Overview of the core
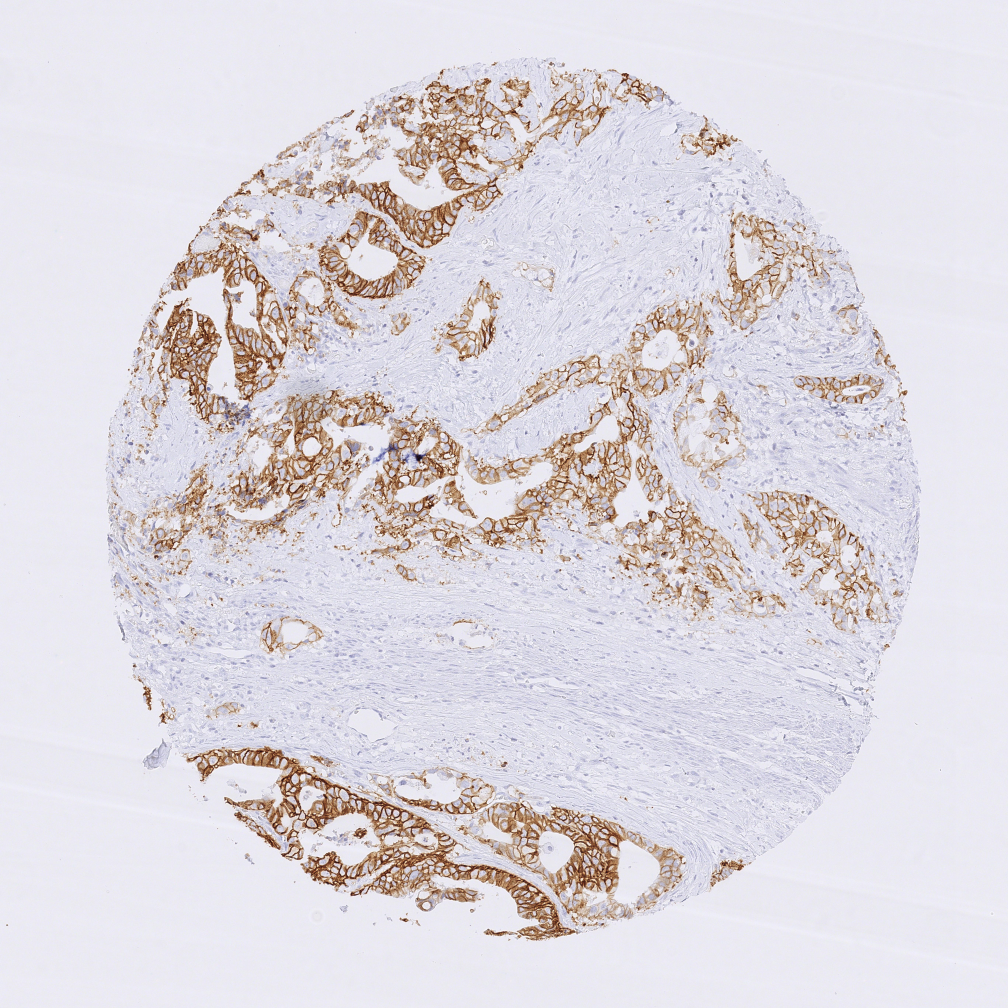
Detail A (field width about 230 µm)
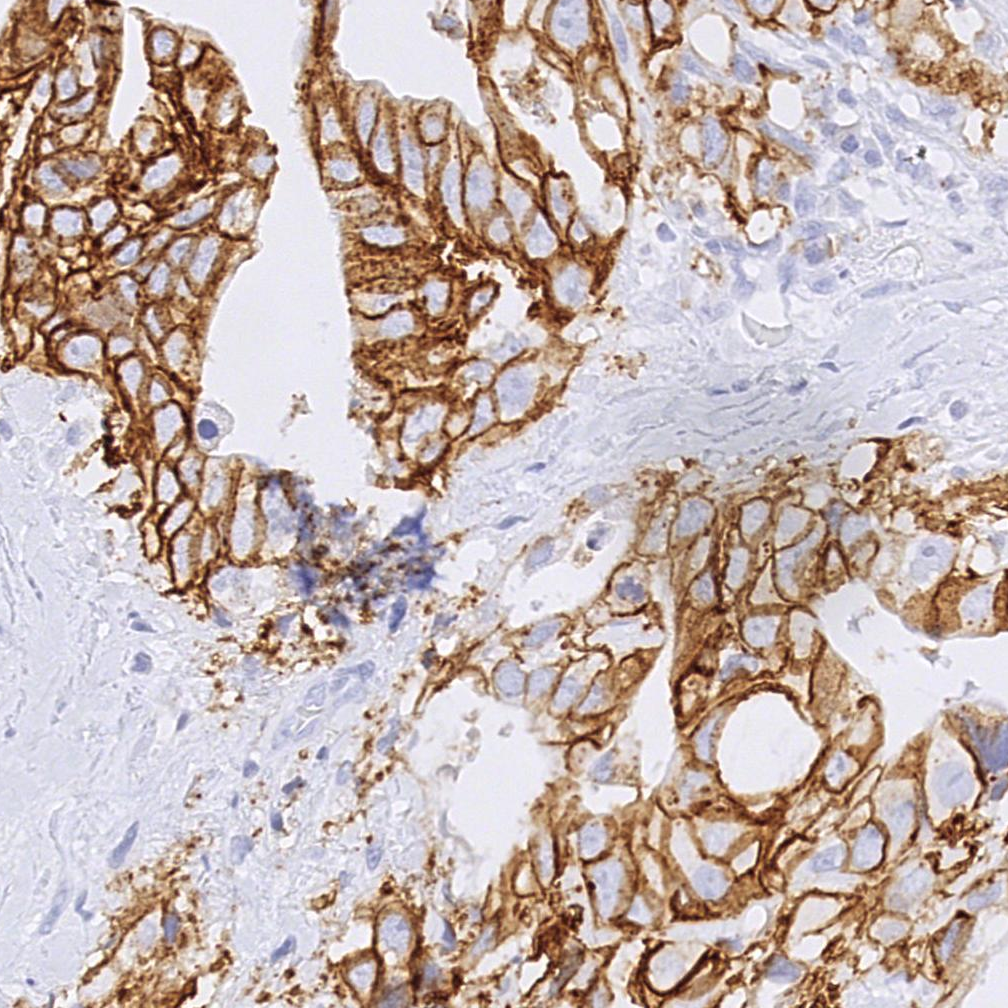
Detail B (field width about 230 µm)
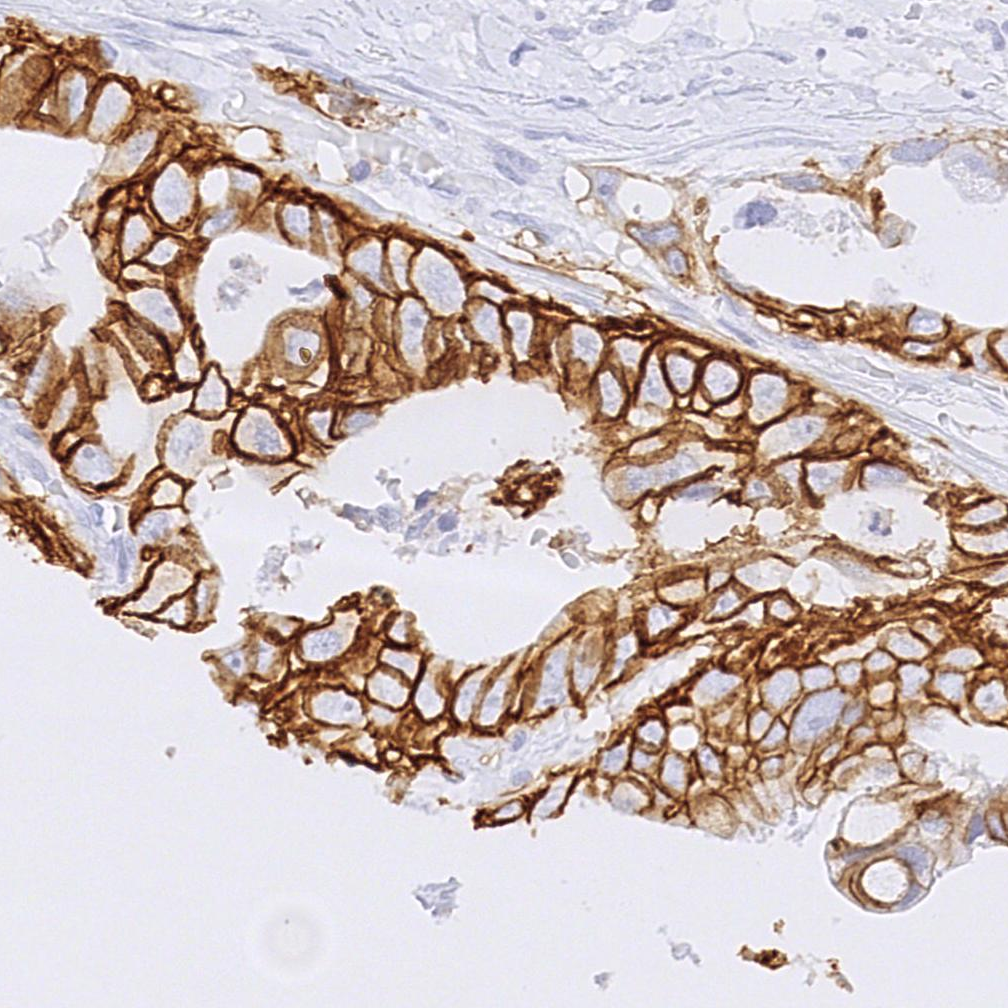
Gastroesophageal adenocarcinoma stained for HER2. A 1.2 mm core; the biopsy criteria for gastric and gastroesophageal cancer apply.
IHC score 3+, positive.